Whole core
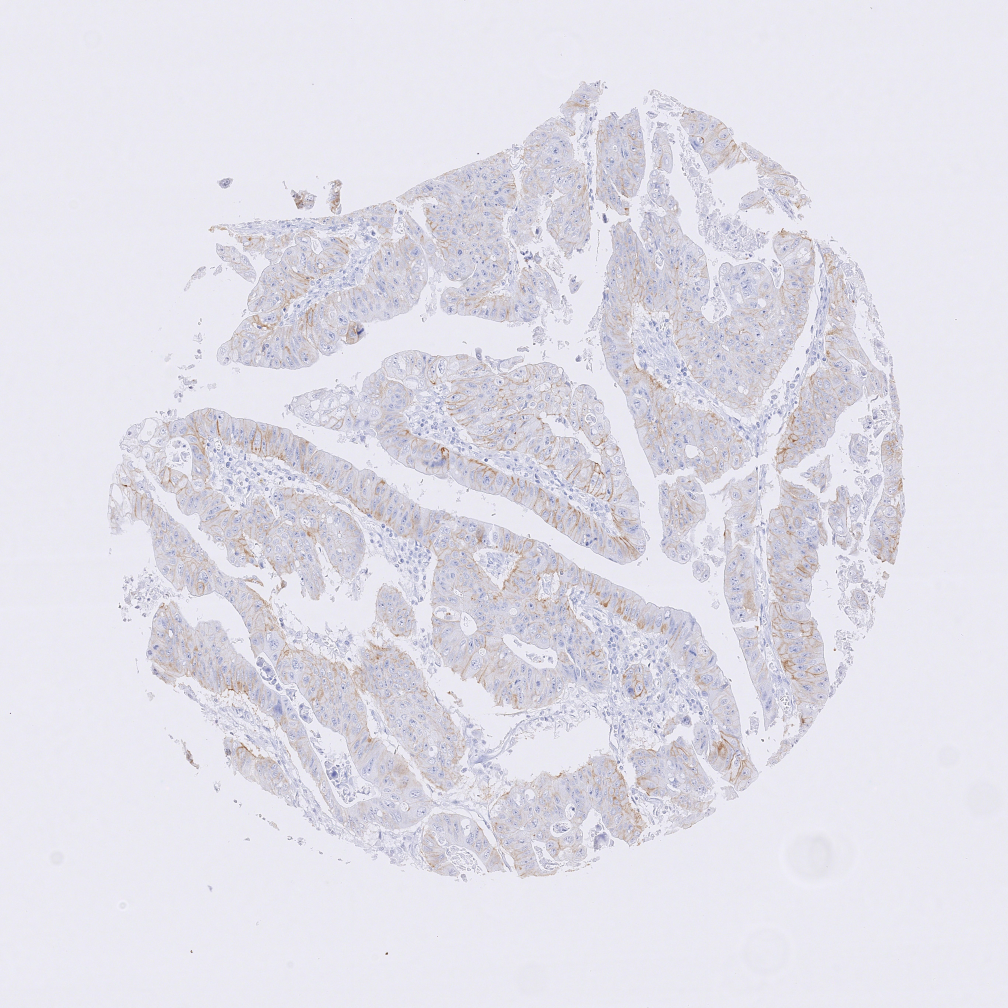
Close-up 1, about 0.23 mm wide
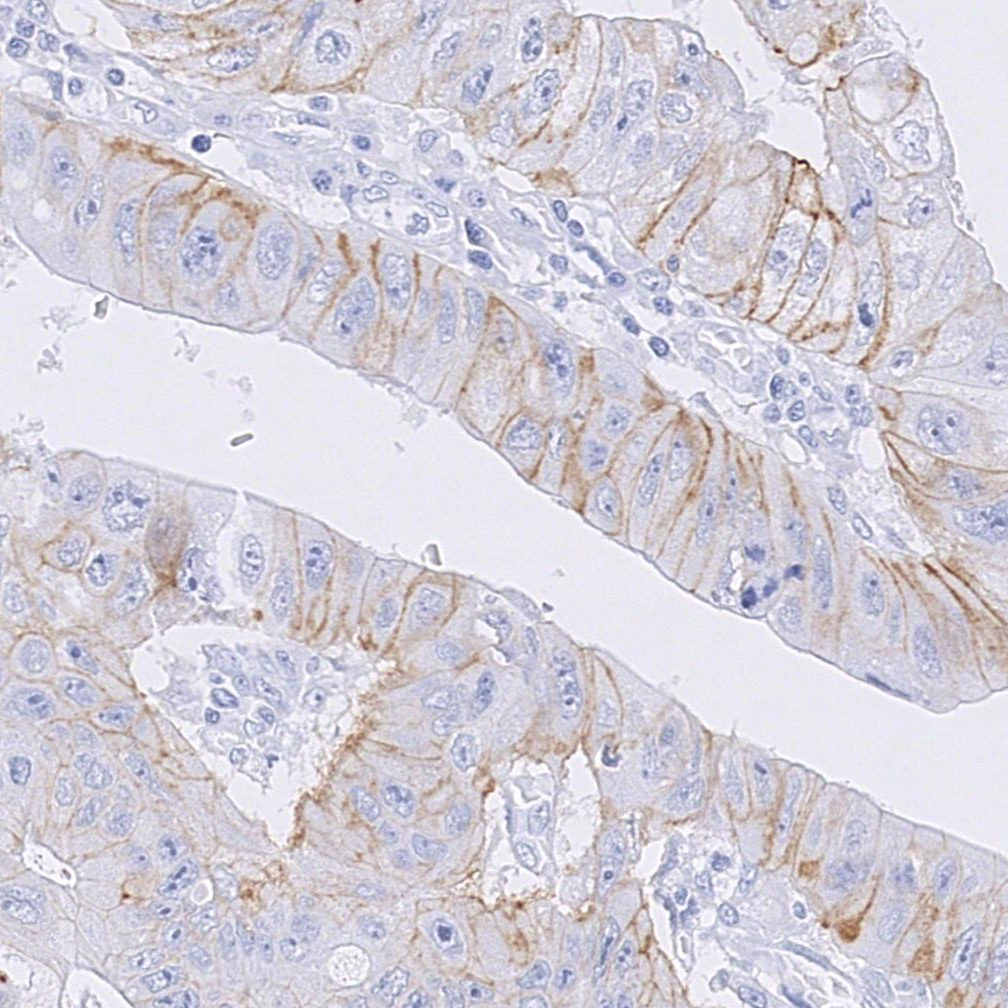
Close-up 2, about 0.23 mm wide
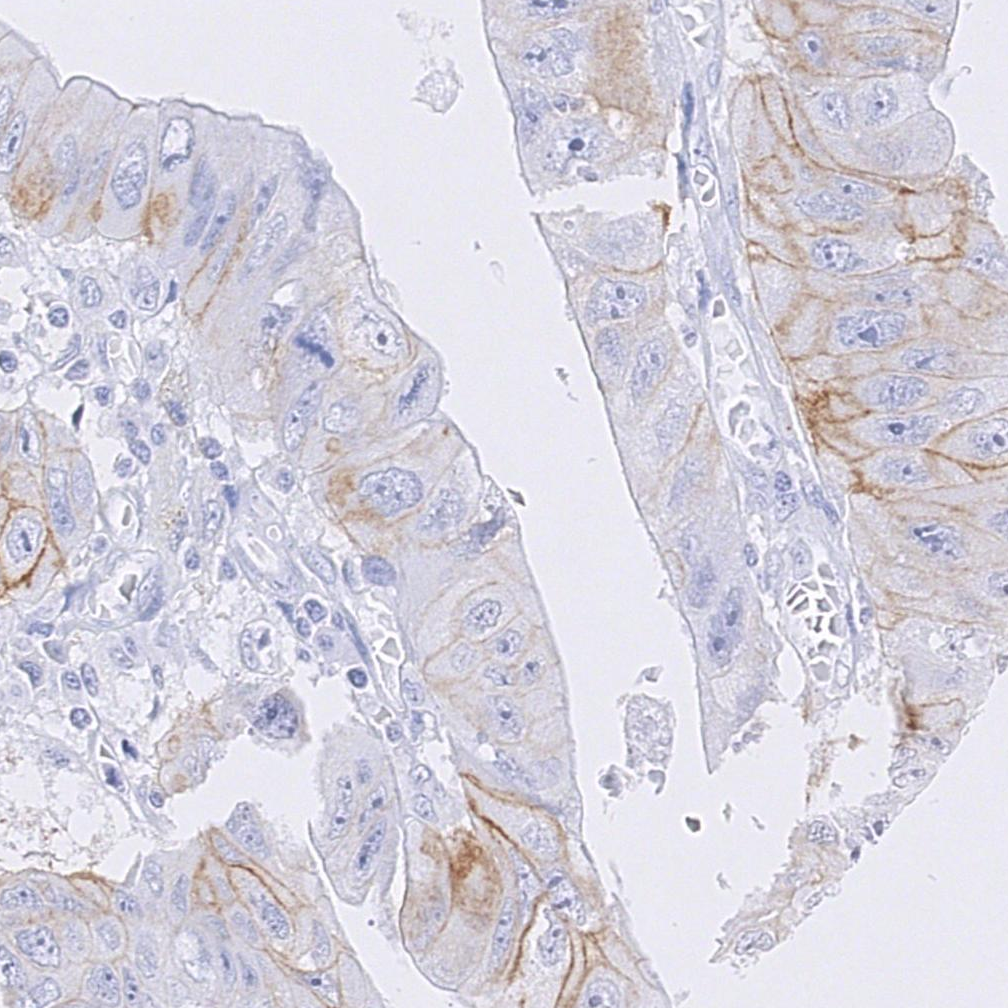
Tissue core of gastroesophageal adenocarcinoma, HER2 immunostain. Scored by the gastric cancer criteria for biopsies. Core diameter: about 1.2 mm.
HER2 score: 2+
Interpretation: equivocal
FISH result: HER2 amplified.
The final HER2 status is positive.